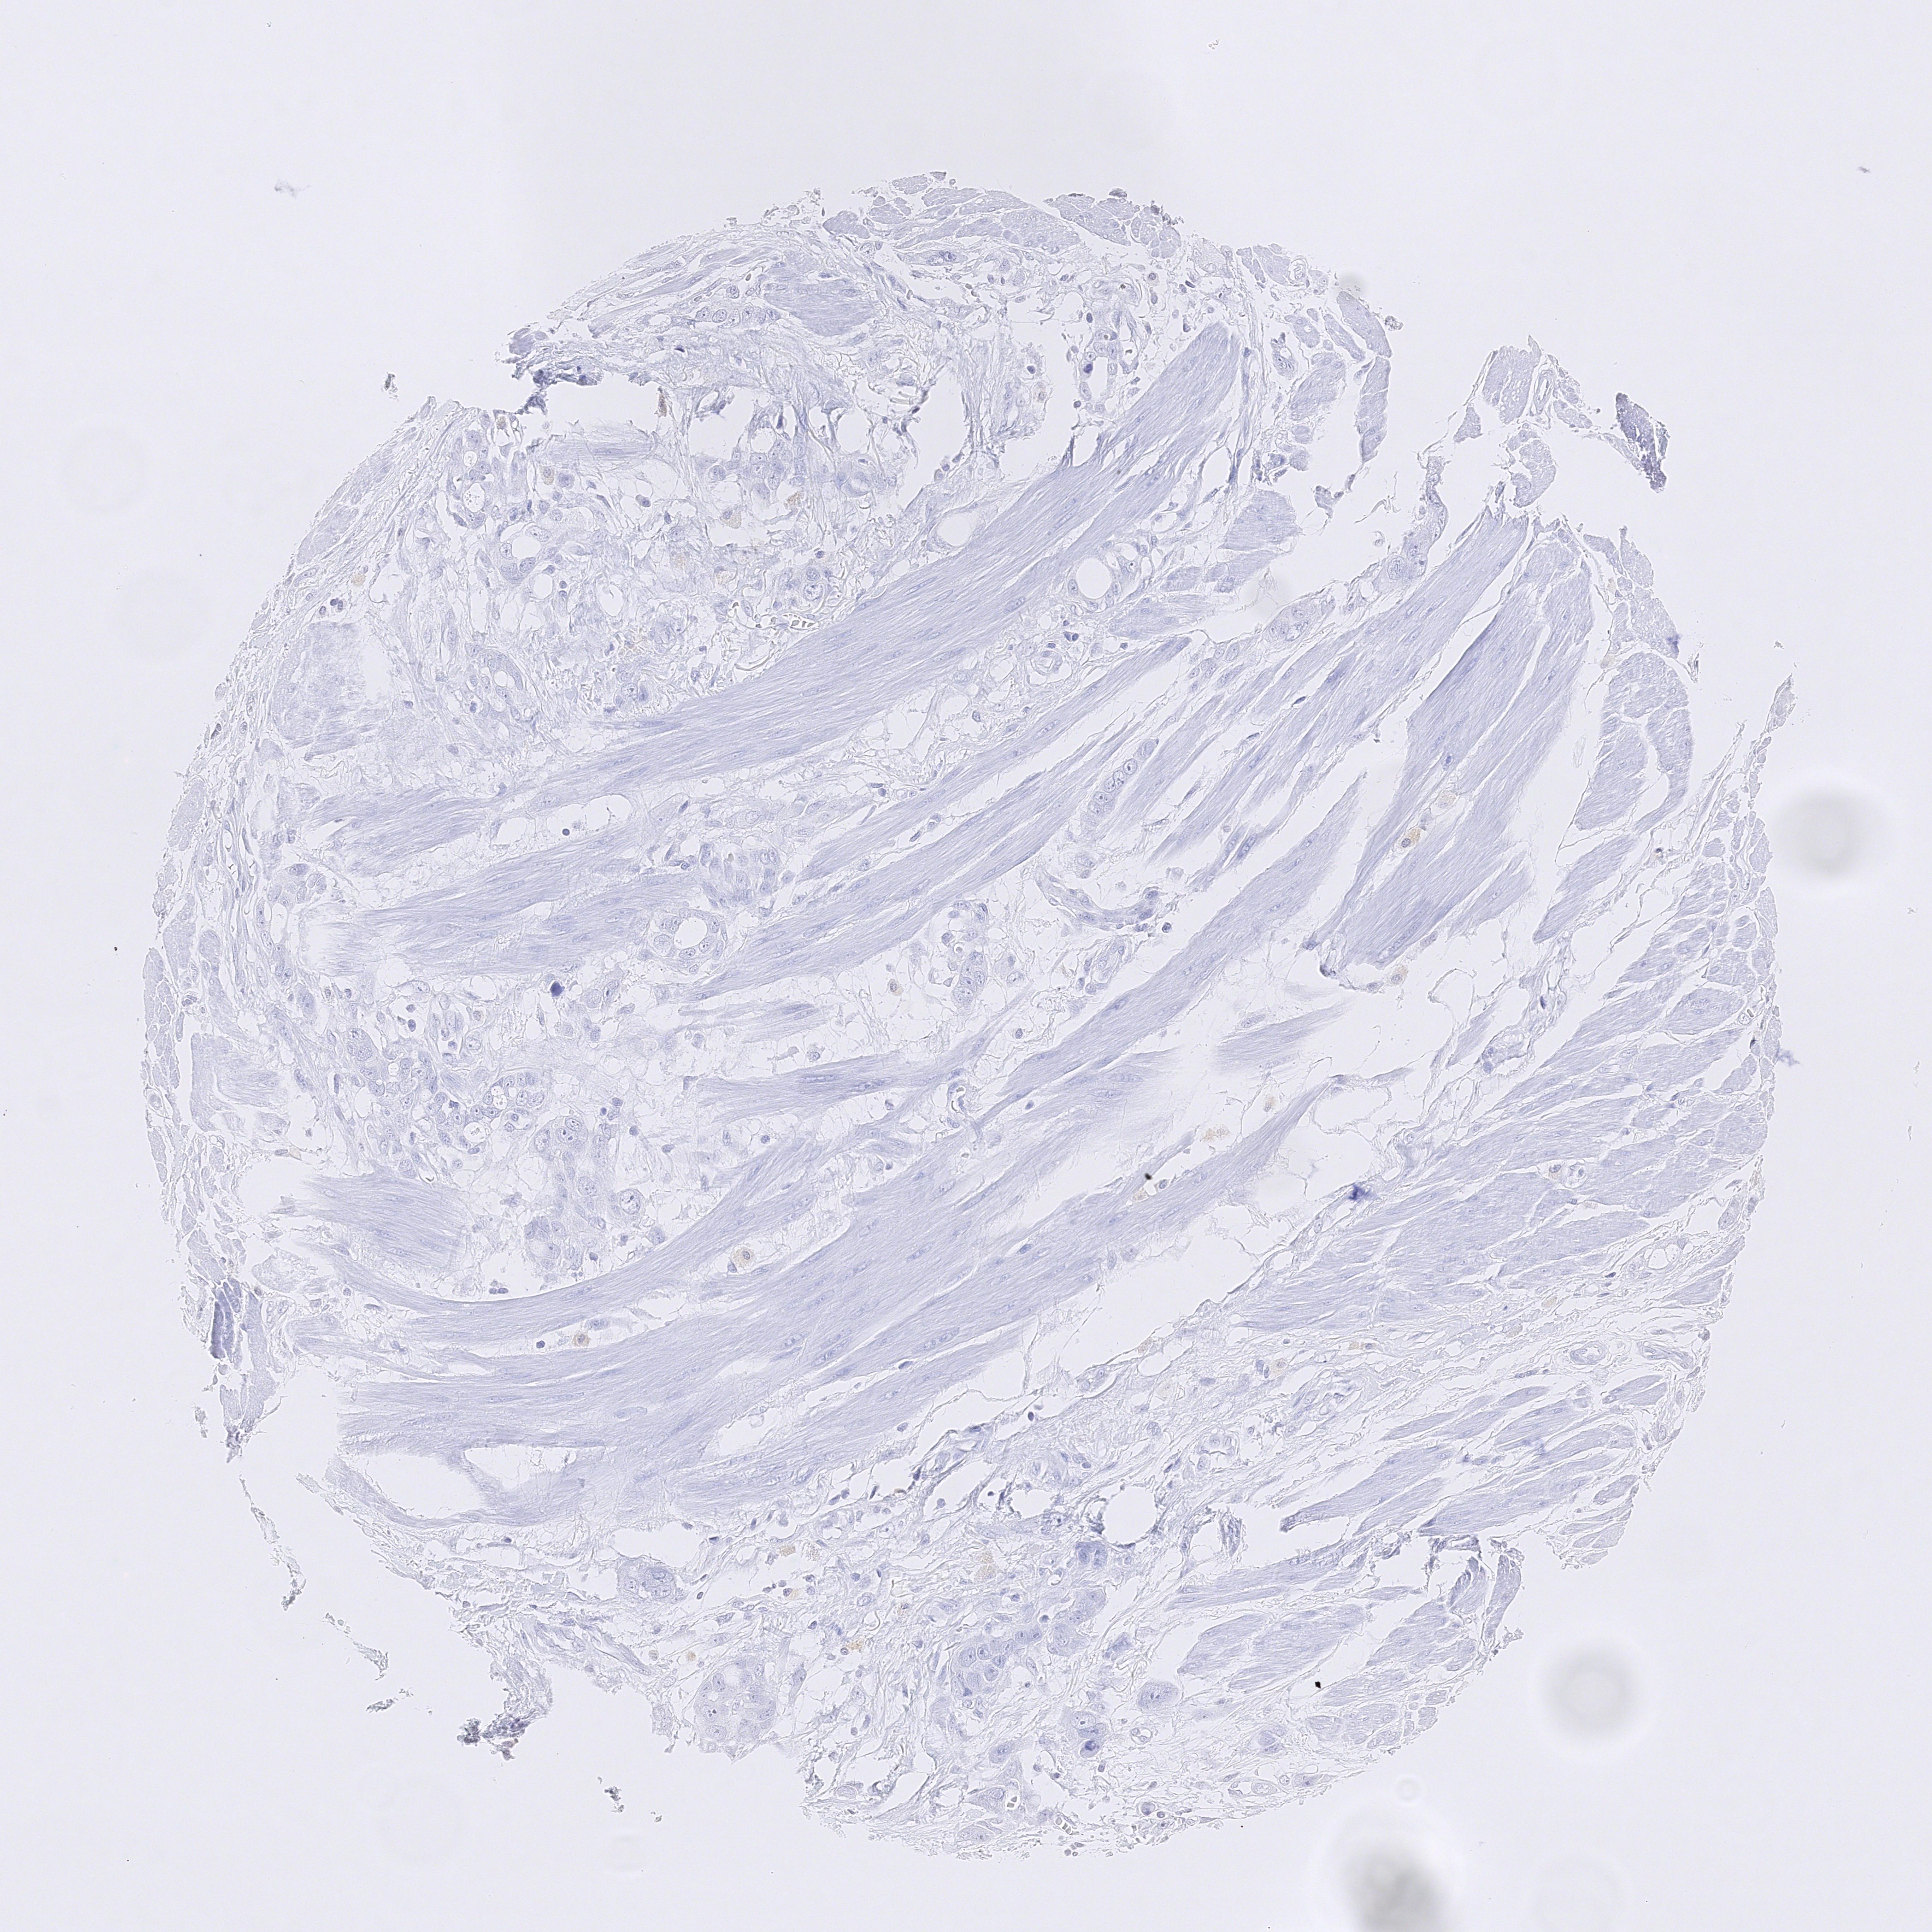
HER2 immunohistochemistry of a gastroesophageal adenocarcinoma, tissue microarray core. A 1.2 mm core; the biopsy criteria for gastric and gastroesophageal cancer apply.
HER2 IHC score: 0
Interpretation: negative